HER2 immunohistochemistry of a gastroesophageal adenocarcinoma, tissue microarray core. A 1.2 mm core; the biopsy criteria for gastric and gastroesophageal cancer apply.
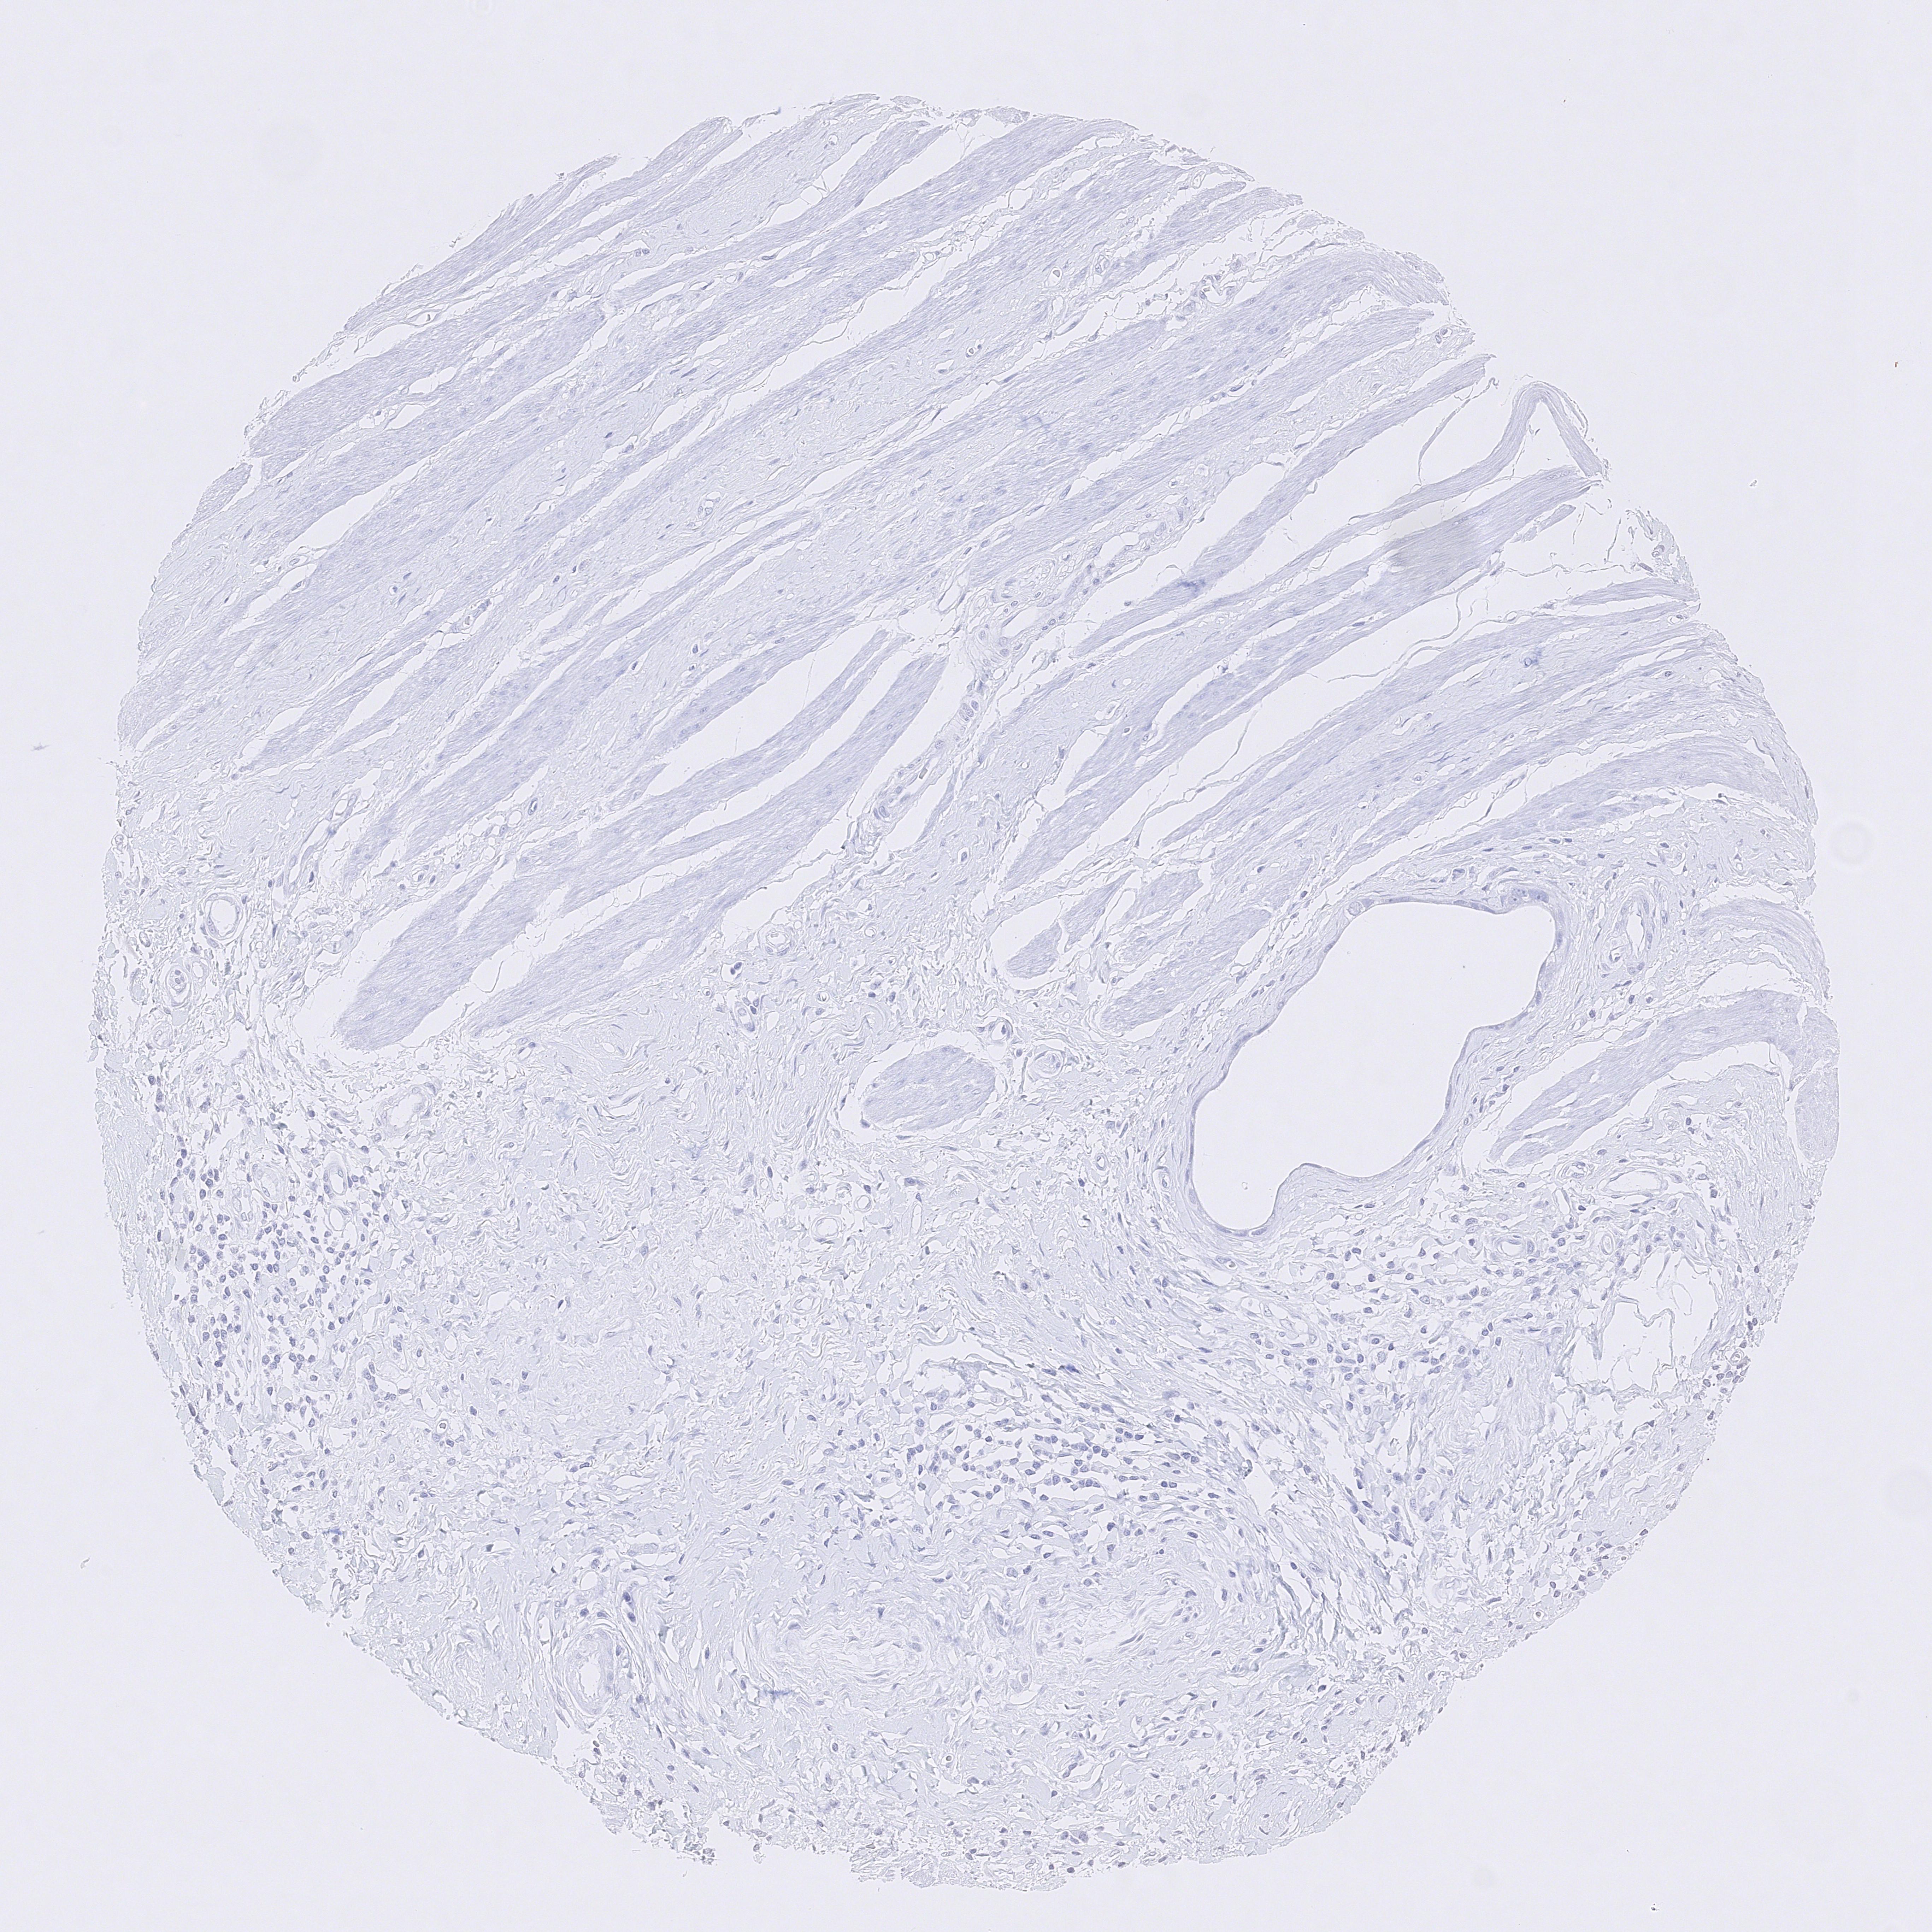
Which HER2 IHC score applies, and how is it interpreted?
HER2 score 0, negative.